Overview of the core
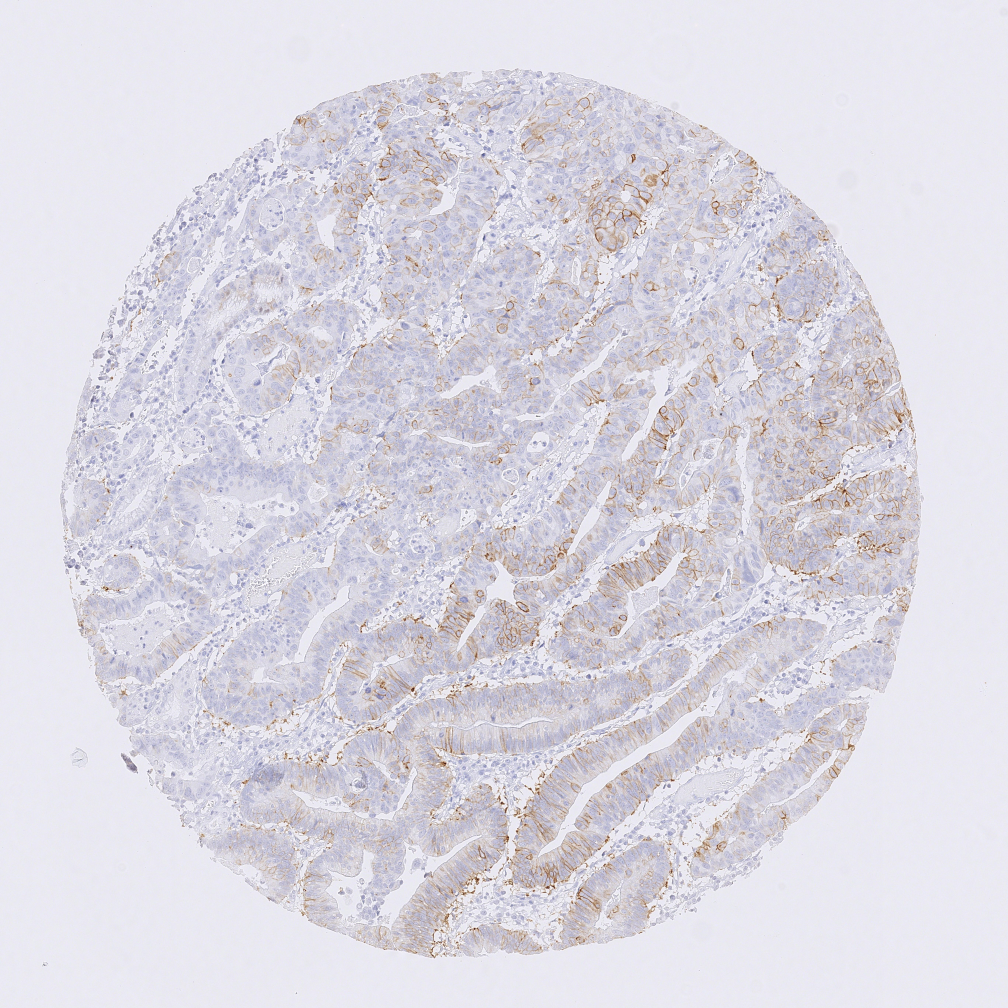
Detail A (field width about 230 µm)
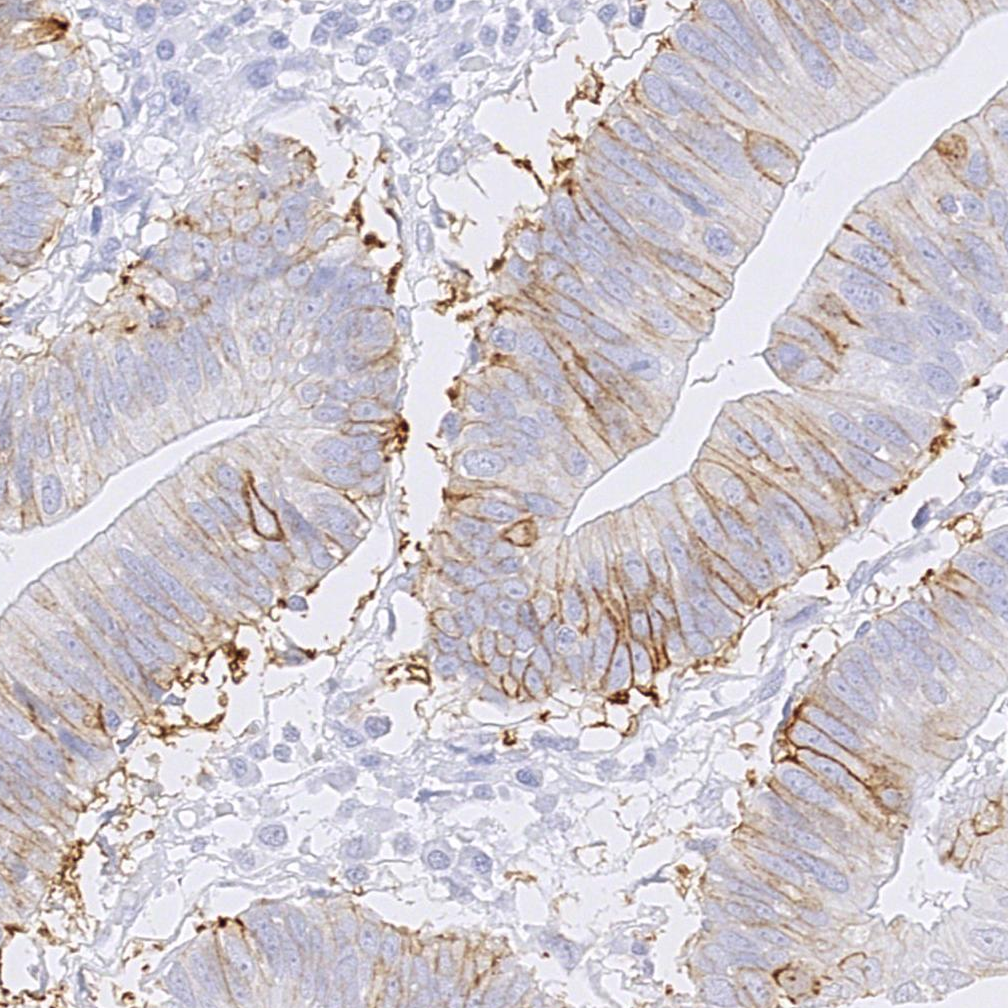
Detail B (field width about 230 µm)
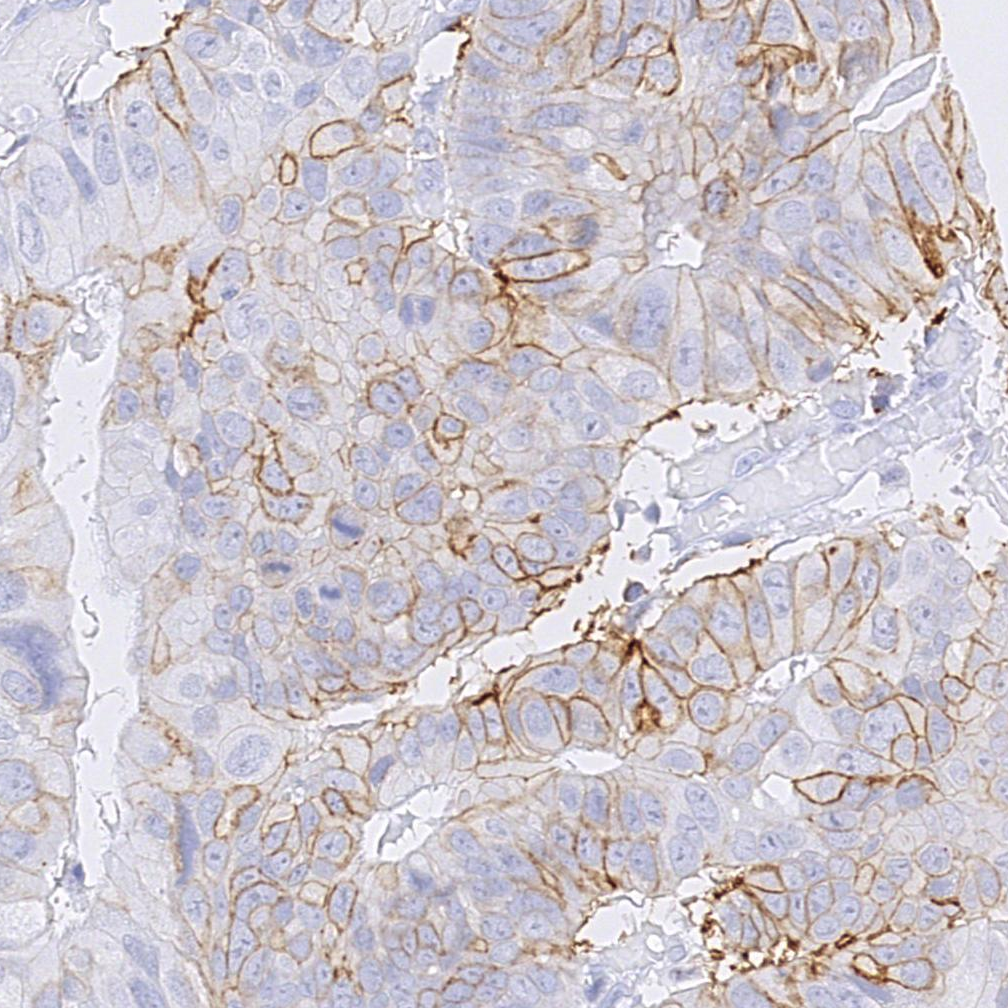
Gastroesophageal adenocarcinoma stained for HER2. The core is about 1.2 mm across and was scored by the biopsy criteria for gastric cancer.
Equivocal for HER2 by immunohistochemistry (score 2+).
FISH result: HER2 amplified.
The final HER2 status is positive.